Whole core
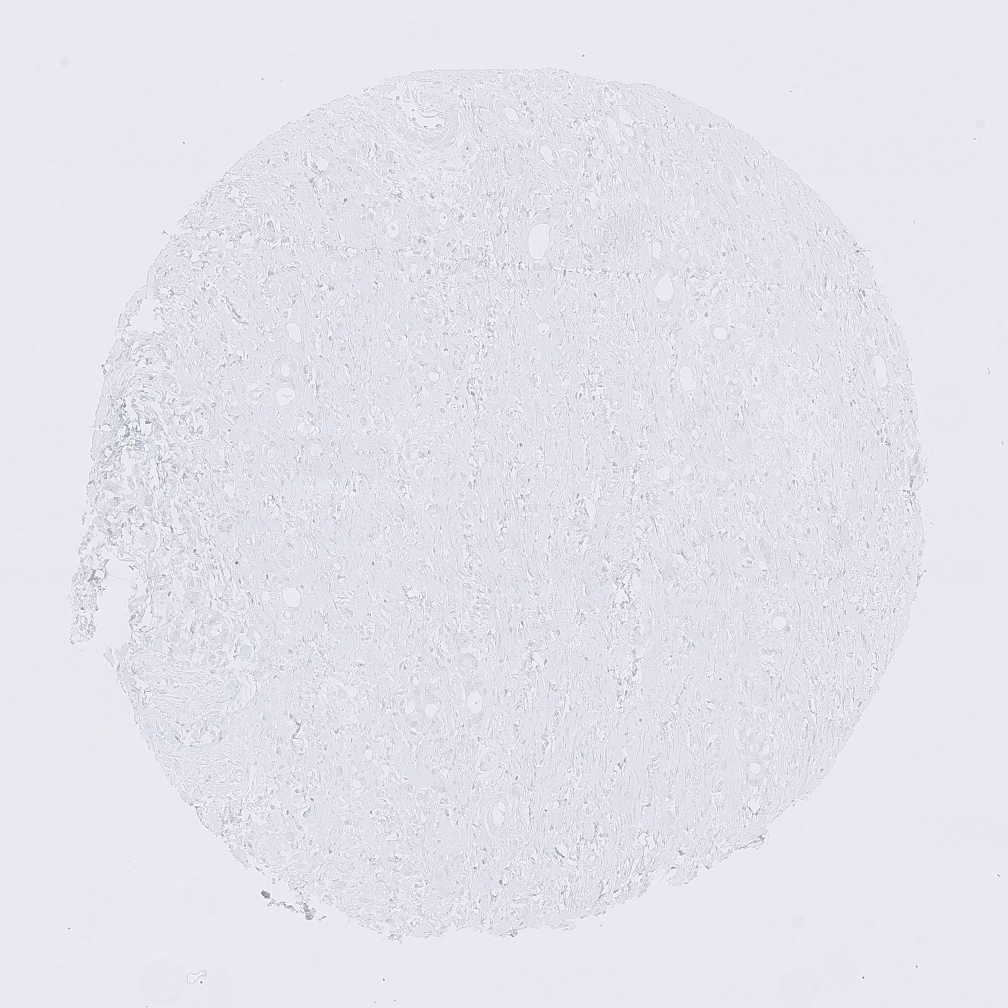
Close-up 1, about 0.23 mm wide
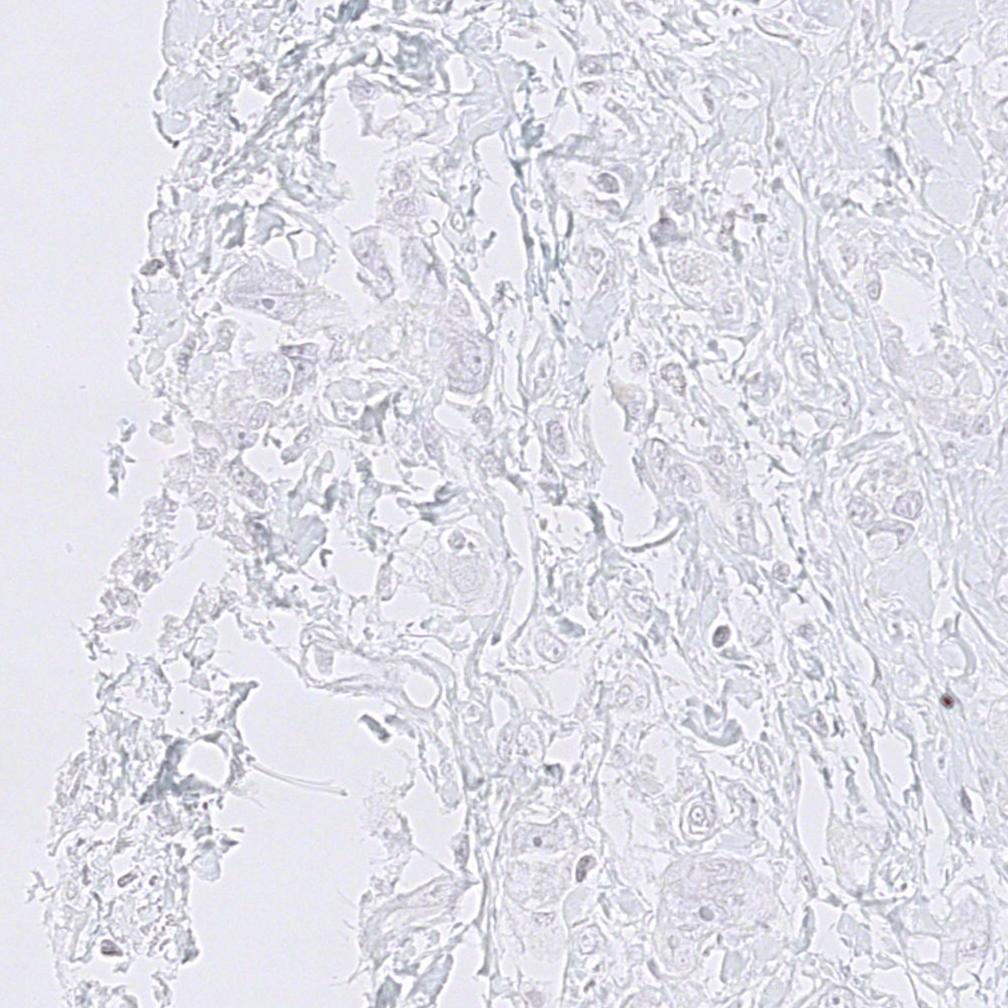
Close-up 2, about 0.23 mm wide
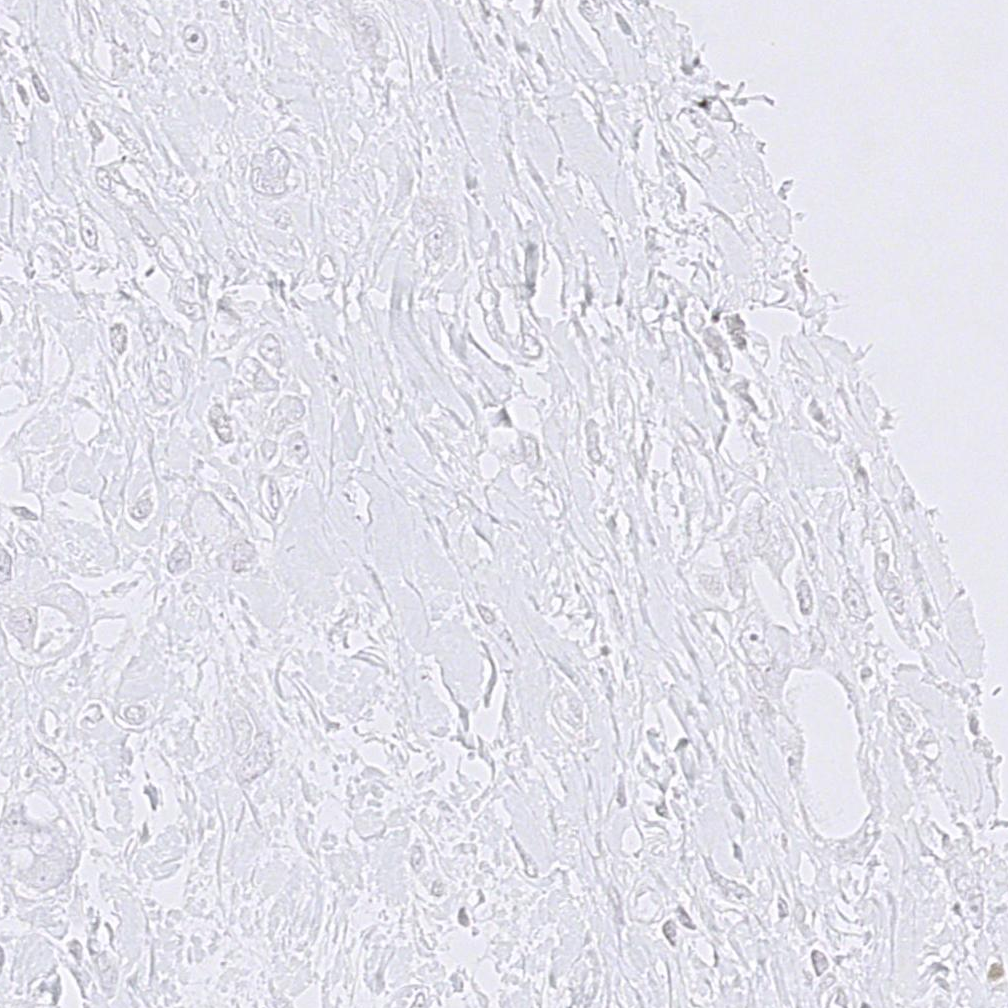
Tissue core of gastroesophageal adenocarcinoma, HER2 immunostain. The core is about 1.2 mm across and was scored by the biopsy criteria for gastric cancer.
IHC score: 0
Interpretation: negative